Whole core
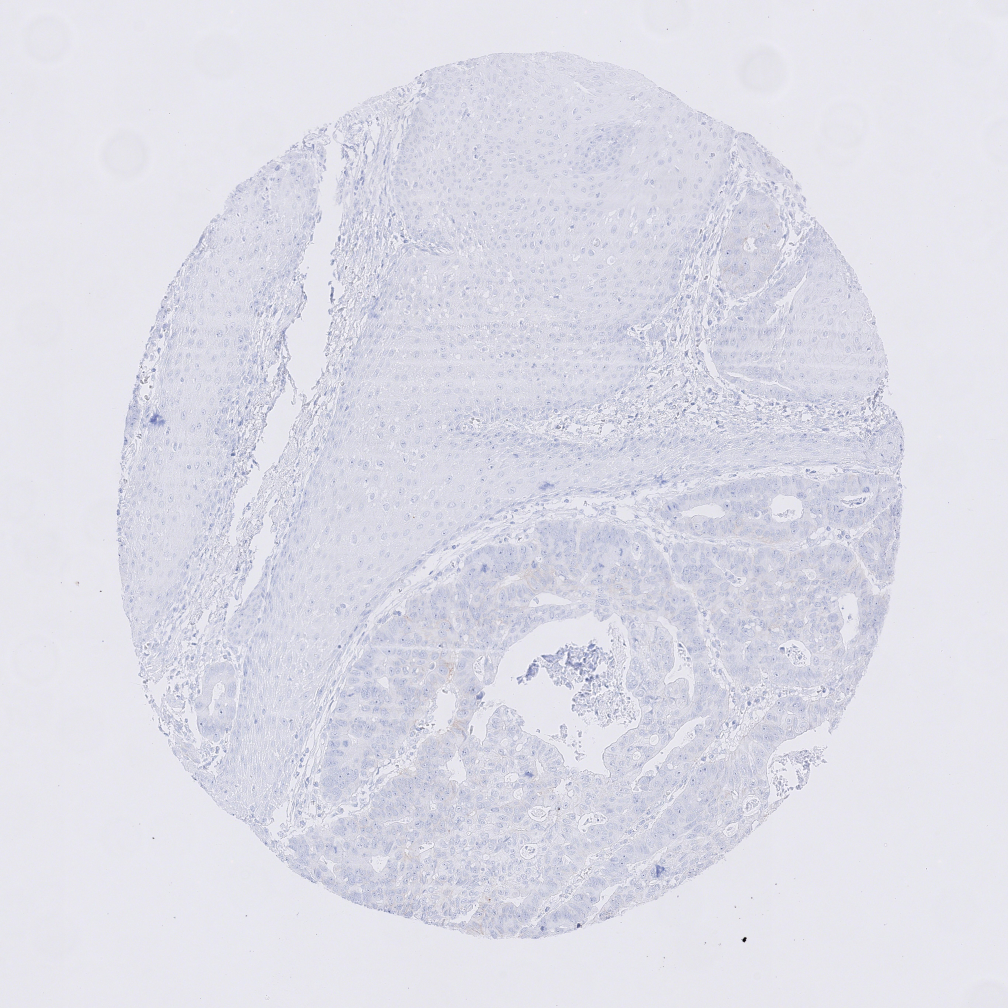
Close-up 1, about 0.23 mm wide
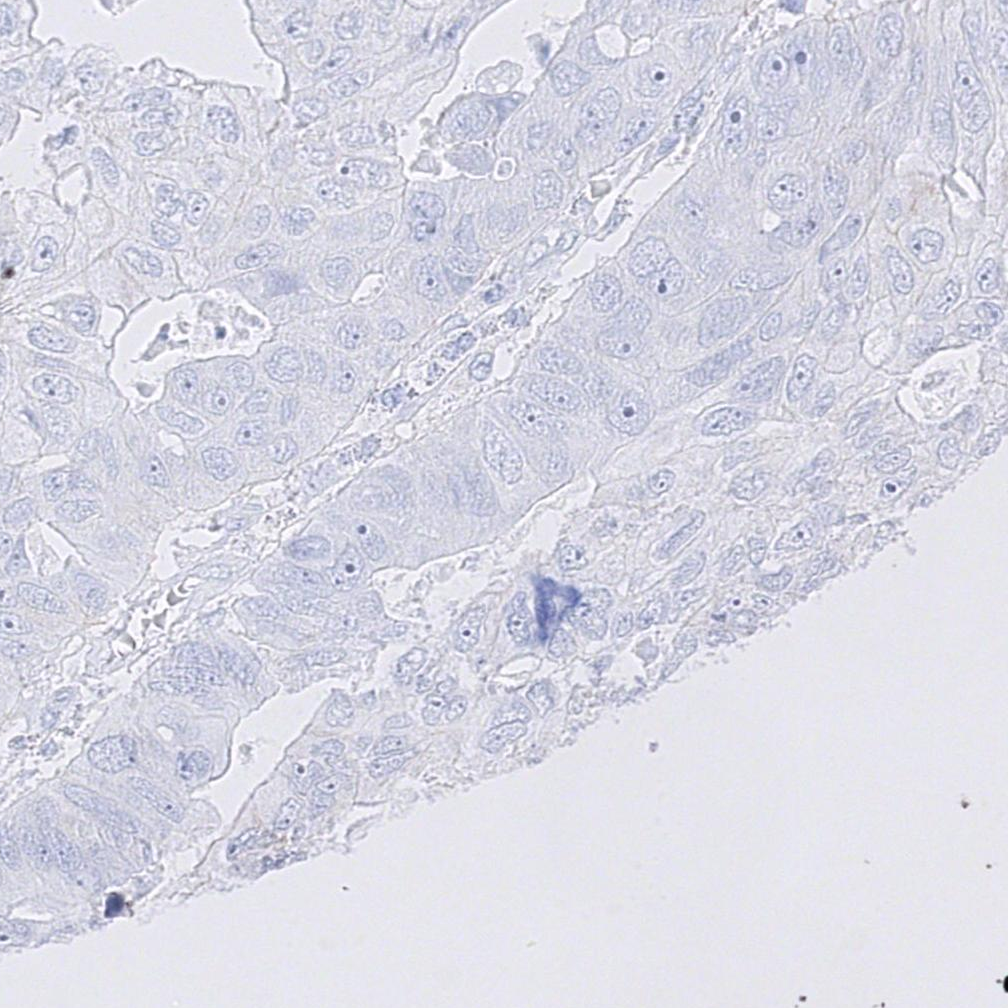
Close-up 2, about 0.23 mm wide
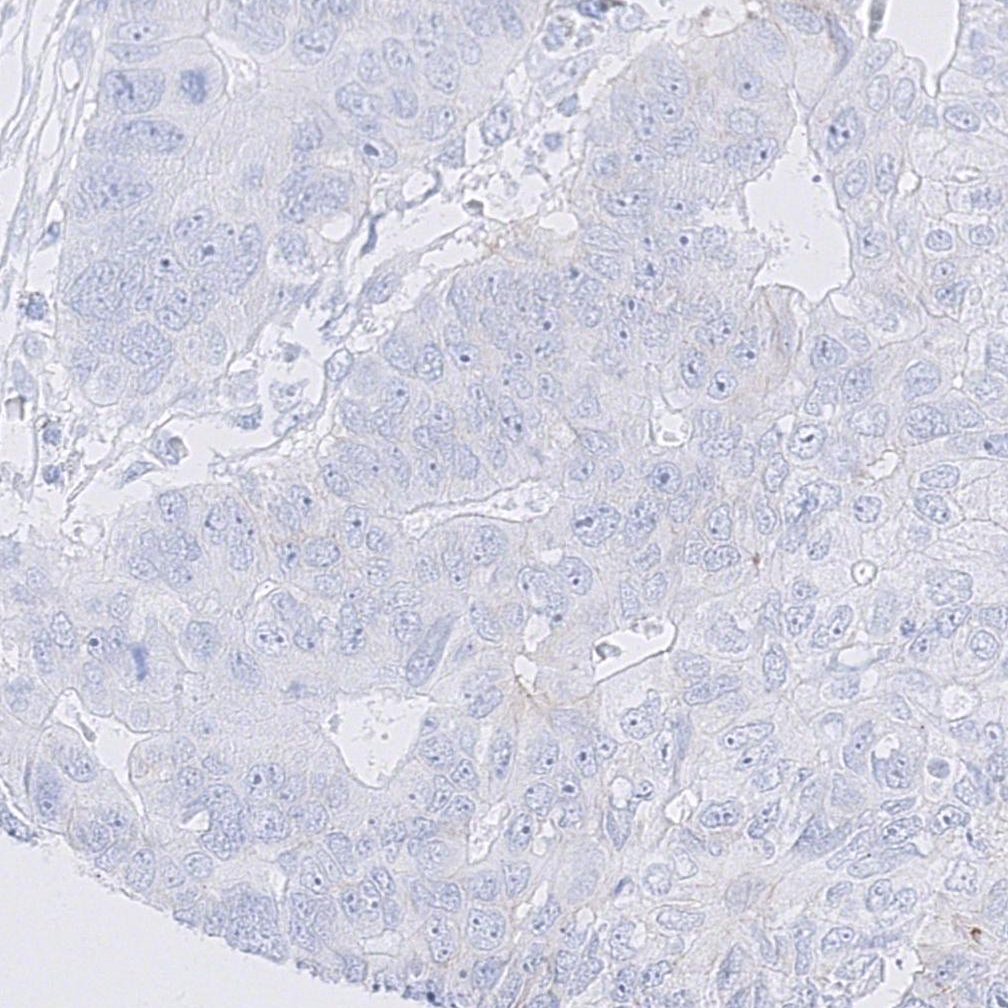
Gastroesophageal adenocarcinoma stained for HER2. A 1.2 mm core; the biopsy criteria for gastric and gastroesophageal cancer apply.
HER2 IHC score: 1+
Interpretation: negative